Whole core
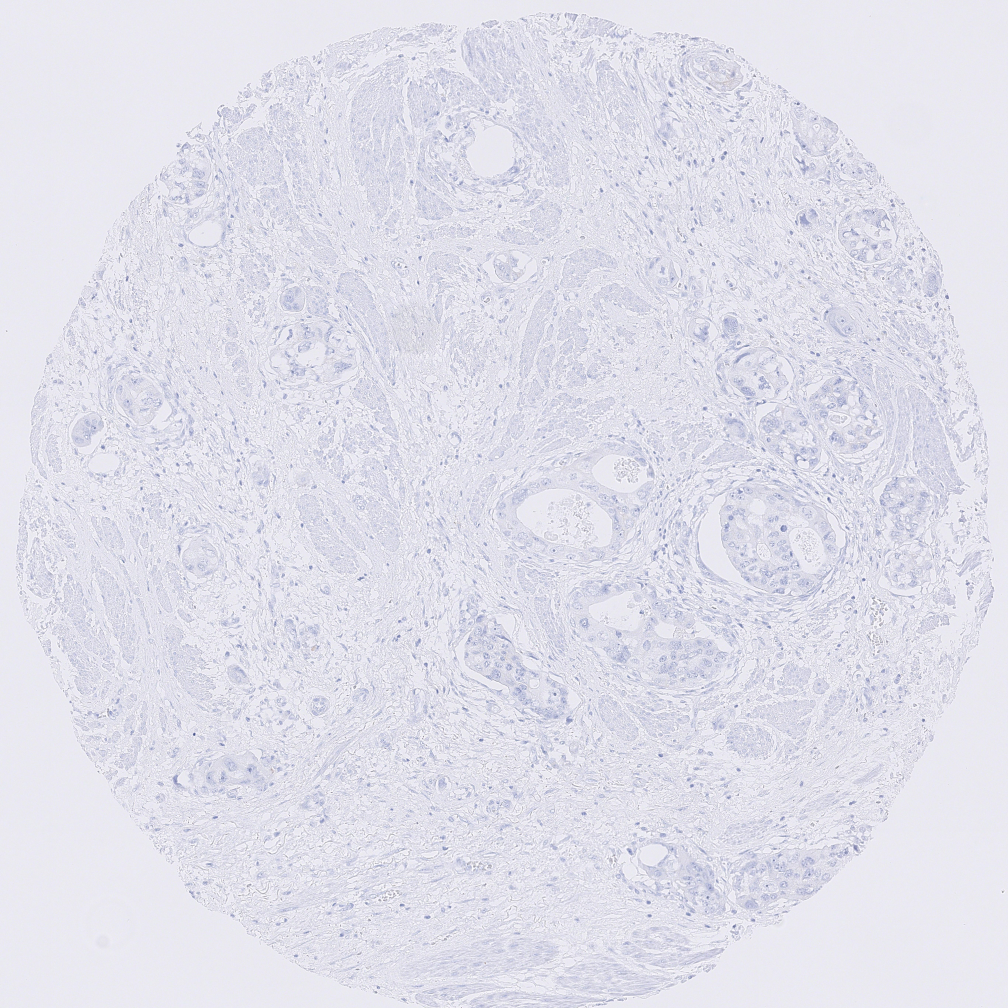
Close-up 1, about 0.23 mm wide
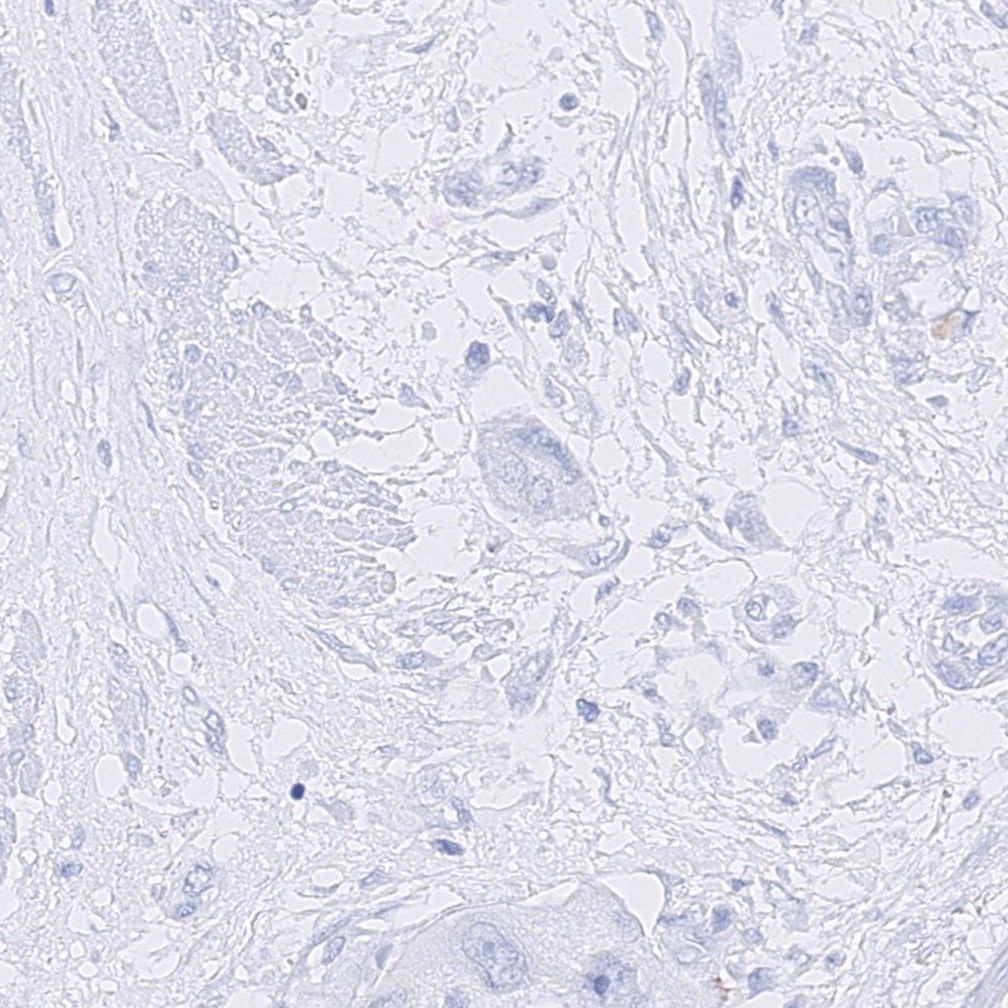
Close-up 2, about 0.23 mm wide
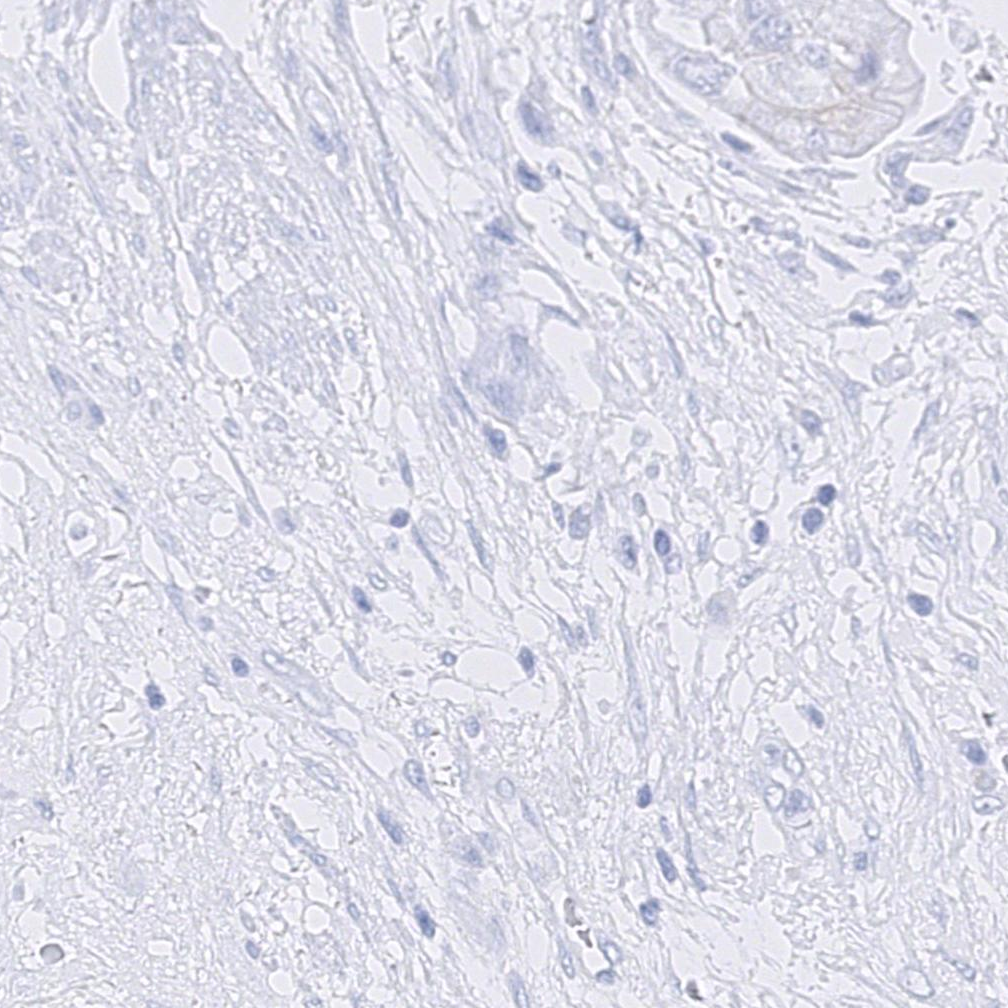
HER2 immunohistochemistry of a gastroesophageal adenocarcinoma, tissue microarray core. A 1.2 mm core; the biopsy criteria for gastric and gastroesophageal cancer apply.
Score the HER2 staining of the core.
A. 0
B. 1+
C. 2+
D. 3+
A. 0